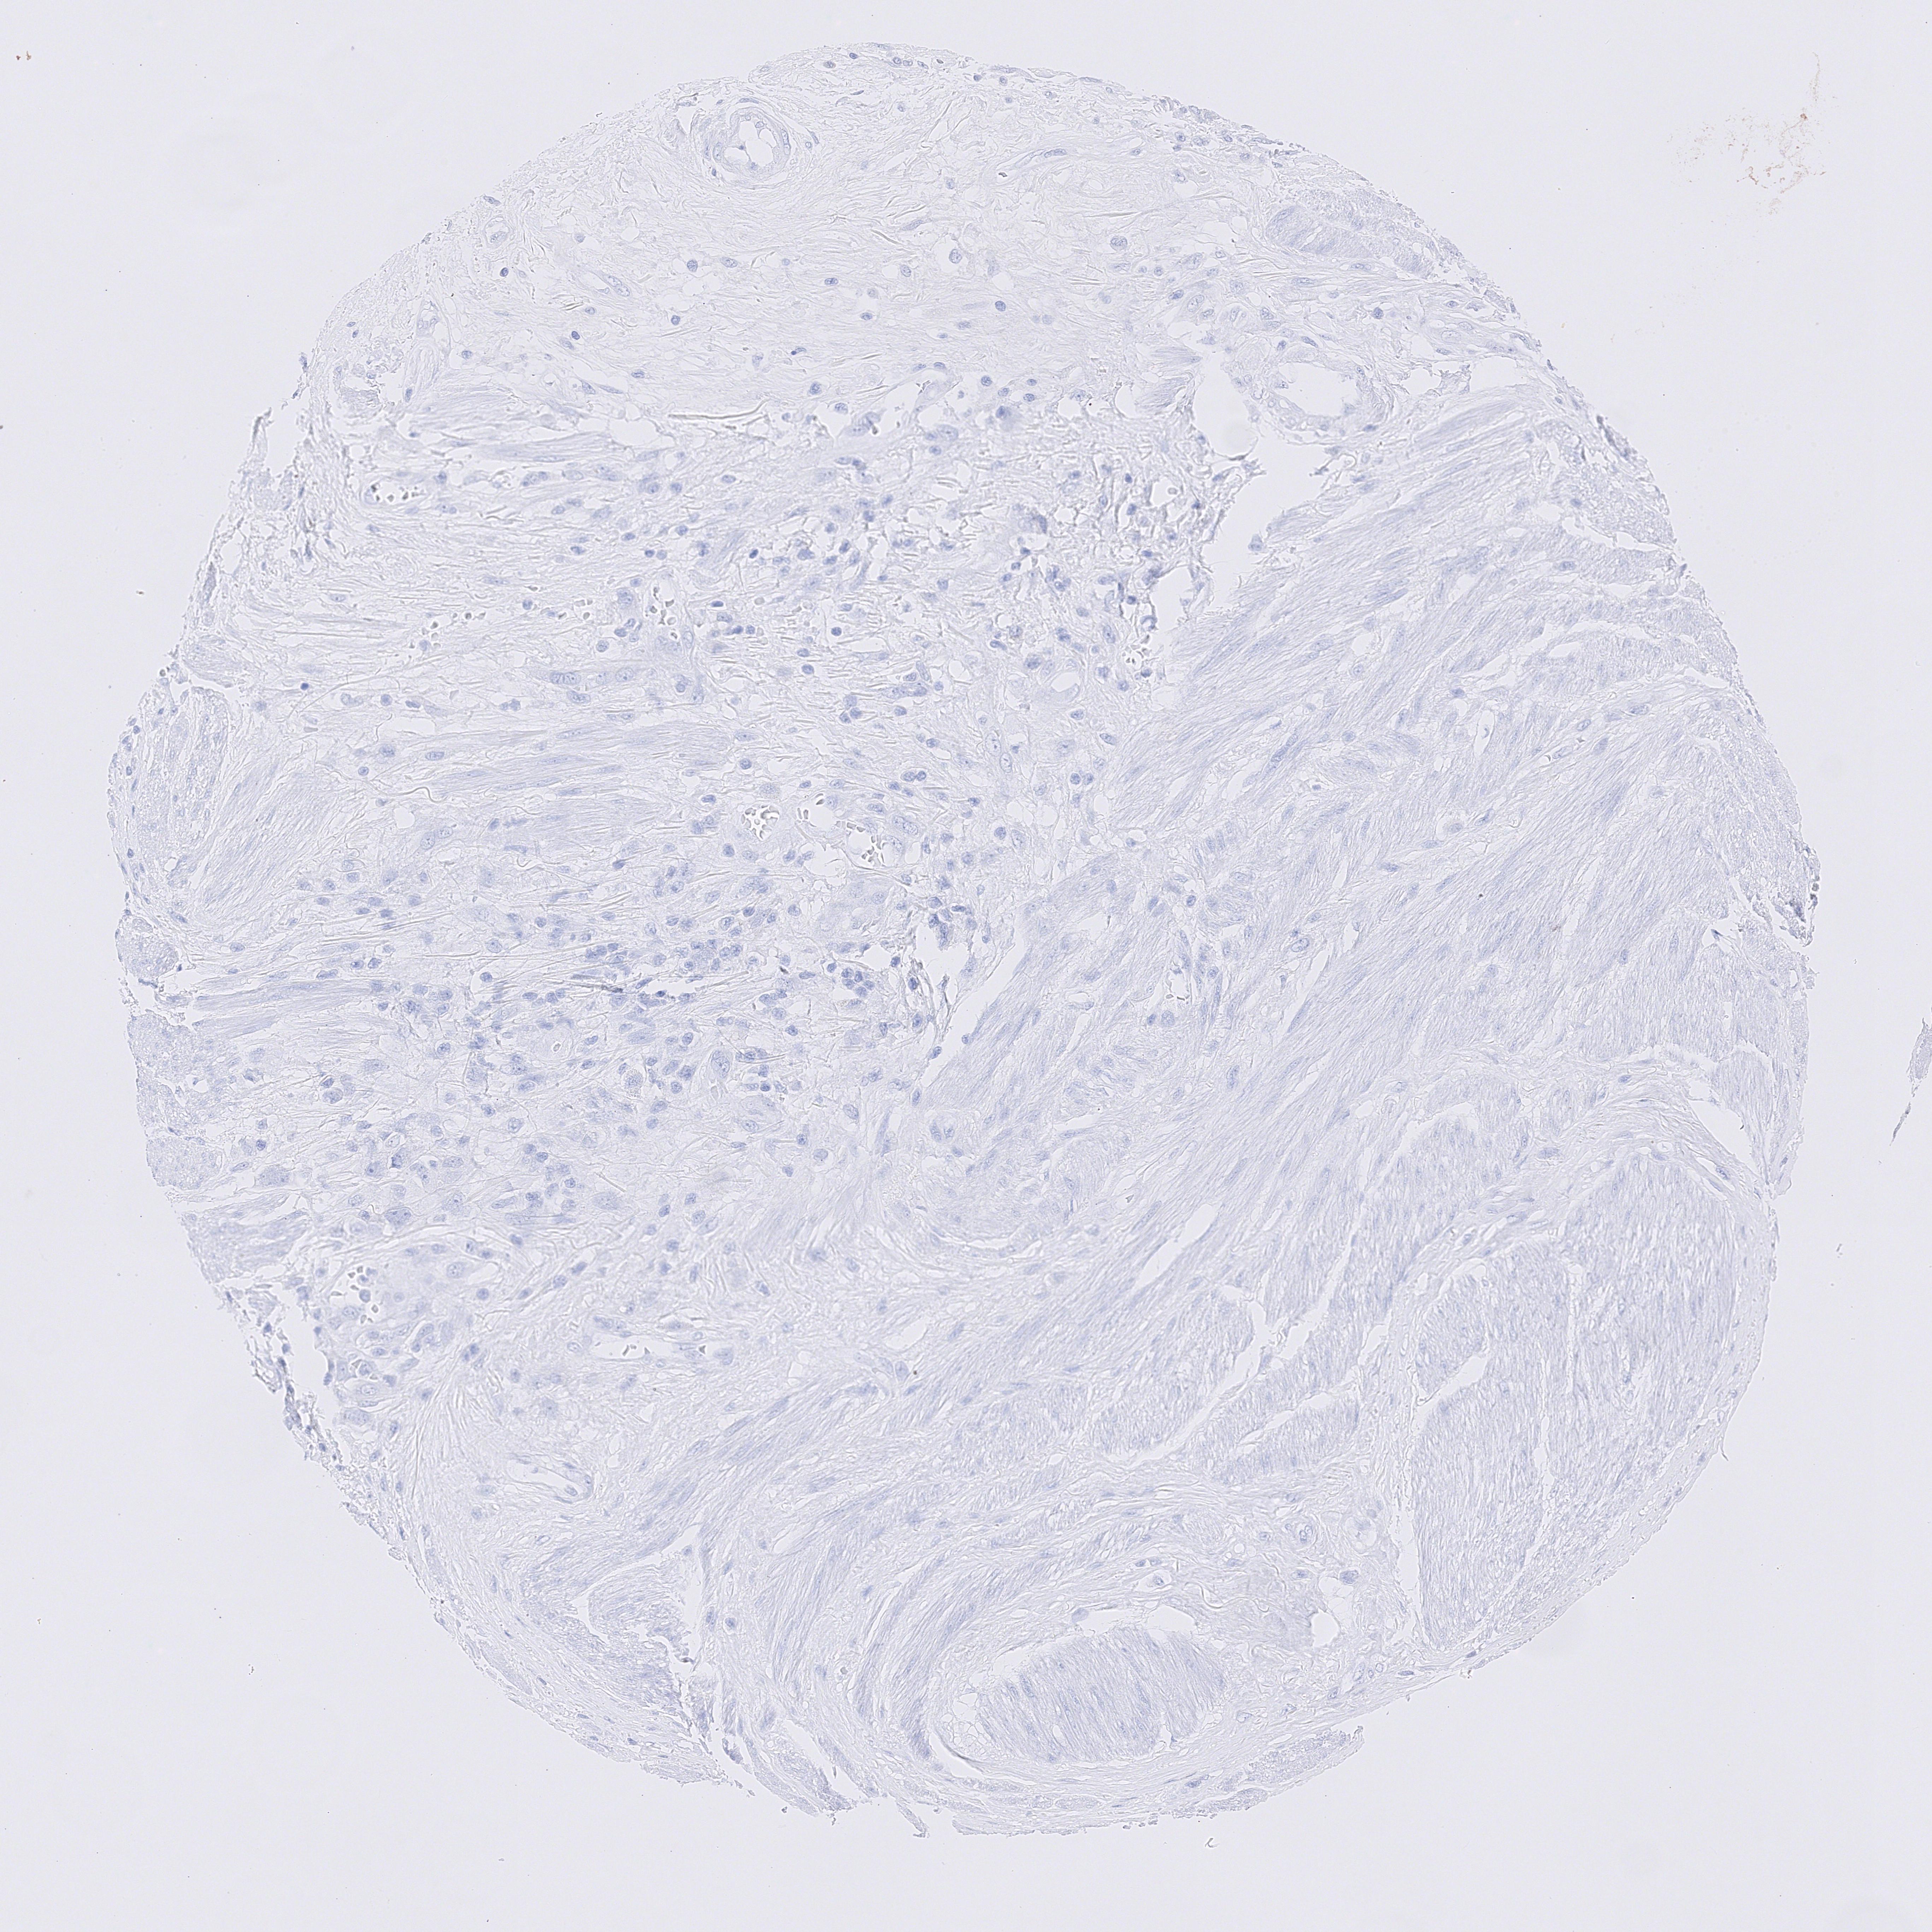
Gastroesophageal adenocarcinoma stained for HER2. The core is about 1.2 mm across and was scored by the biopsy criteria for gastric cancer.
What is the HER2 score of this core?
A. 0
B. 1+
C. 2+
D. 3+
A. 0